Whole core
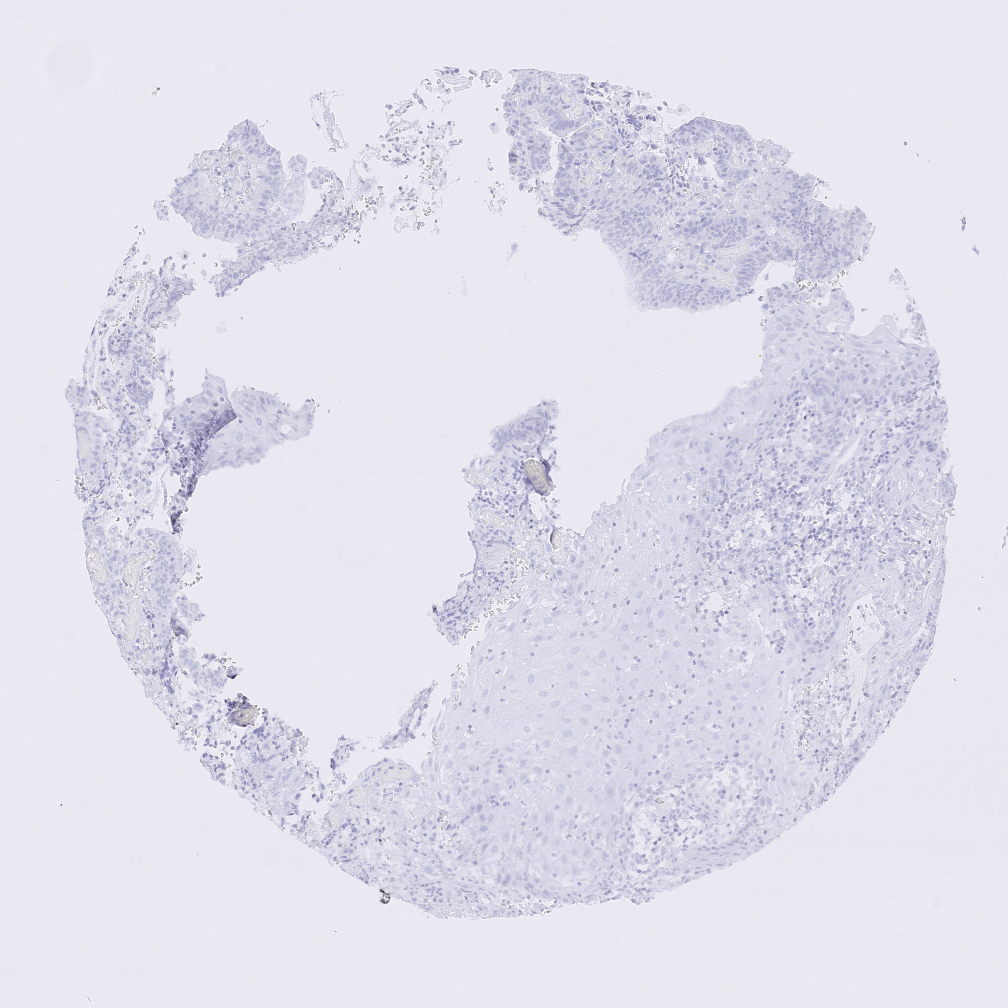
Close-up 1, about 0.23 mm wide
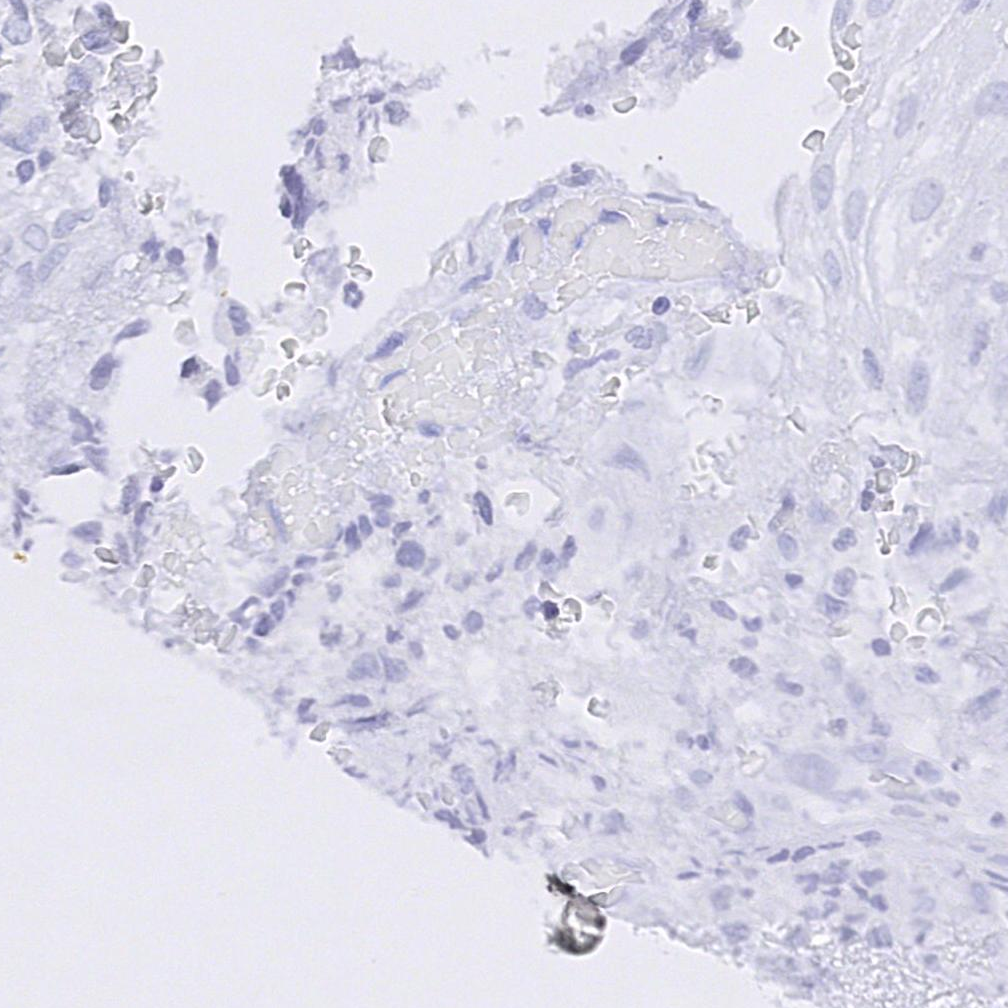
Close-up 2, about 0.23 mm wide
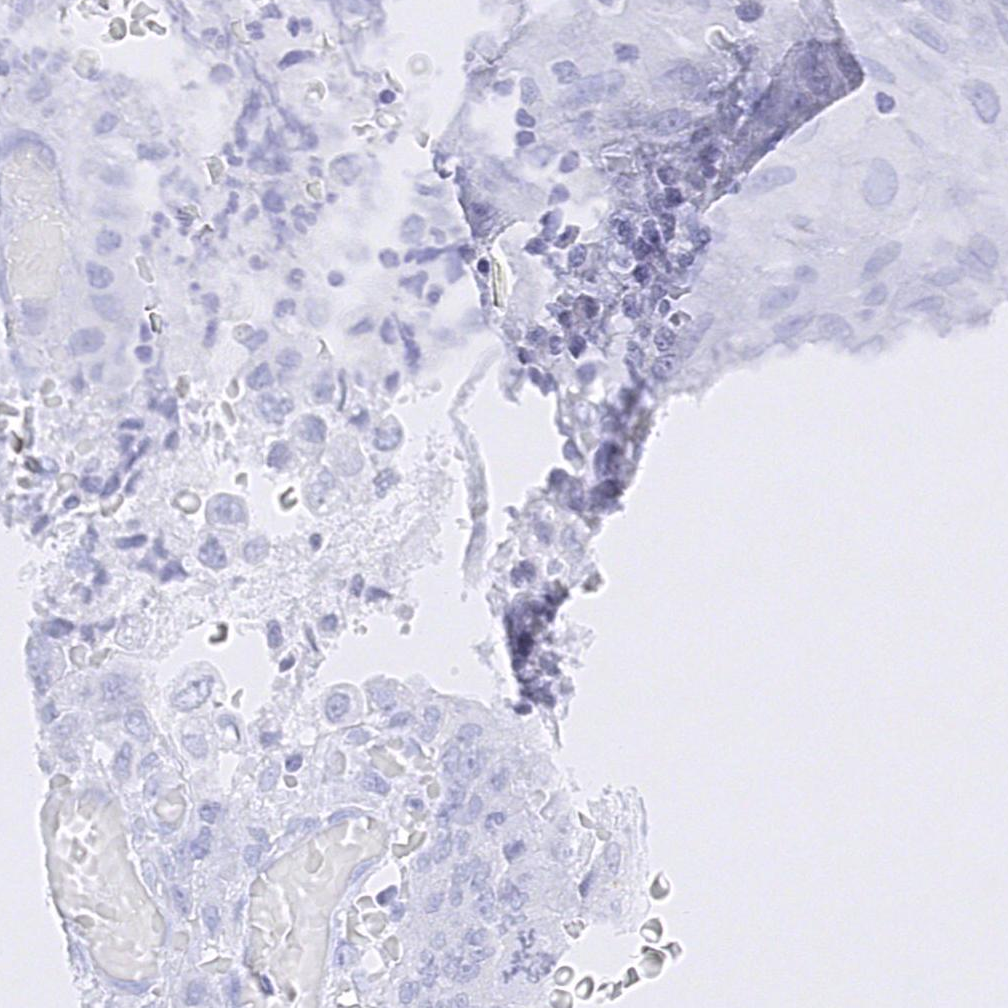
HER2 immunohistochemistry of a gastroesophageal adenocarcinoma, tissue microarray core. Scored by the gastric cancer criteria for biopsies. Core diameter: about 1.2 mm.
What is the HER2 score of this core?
Score 0, which is negative.